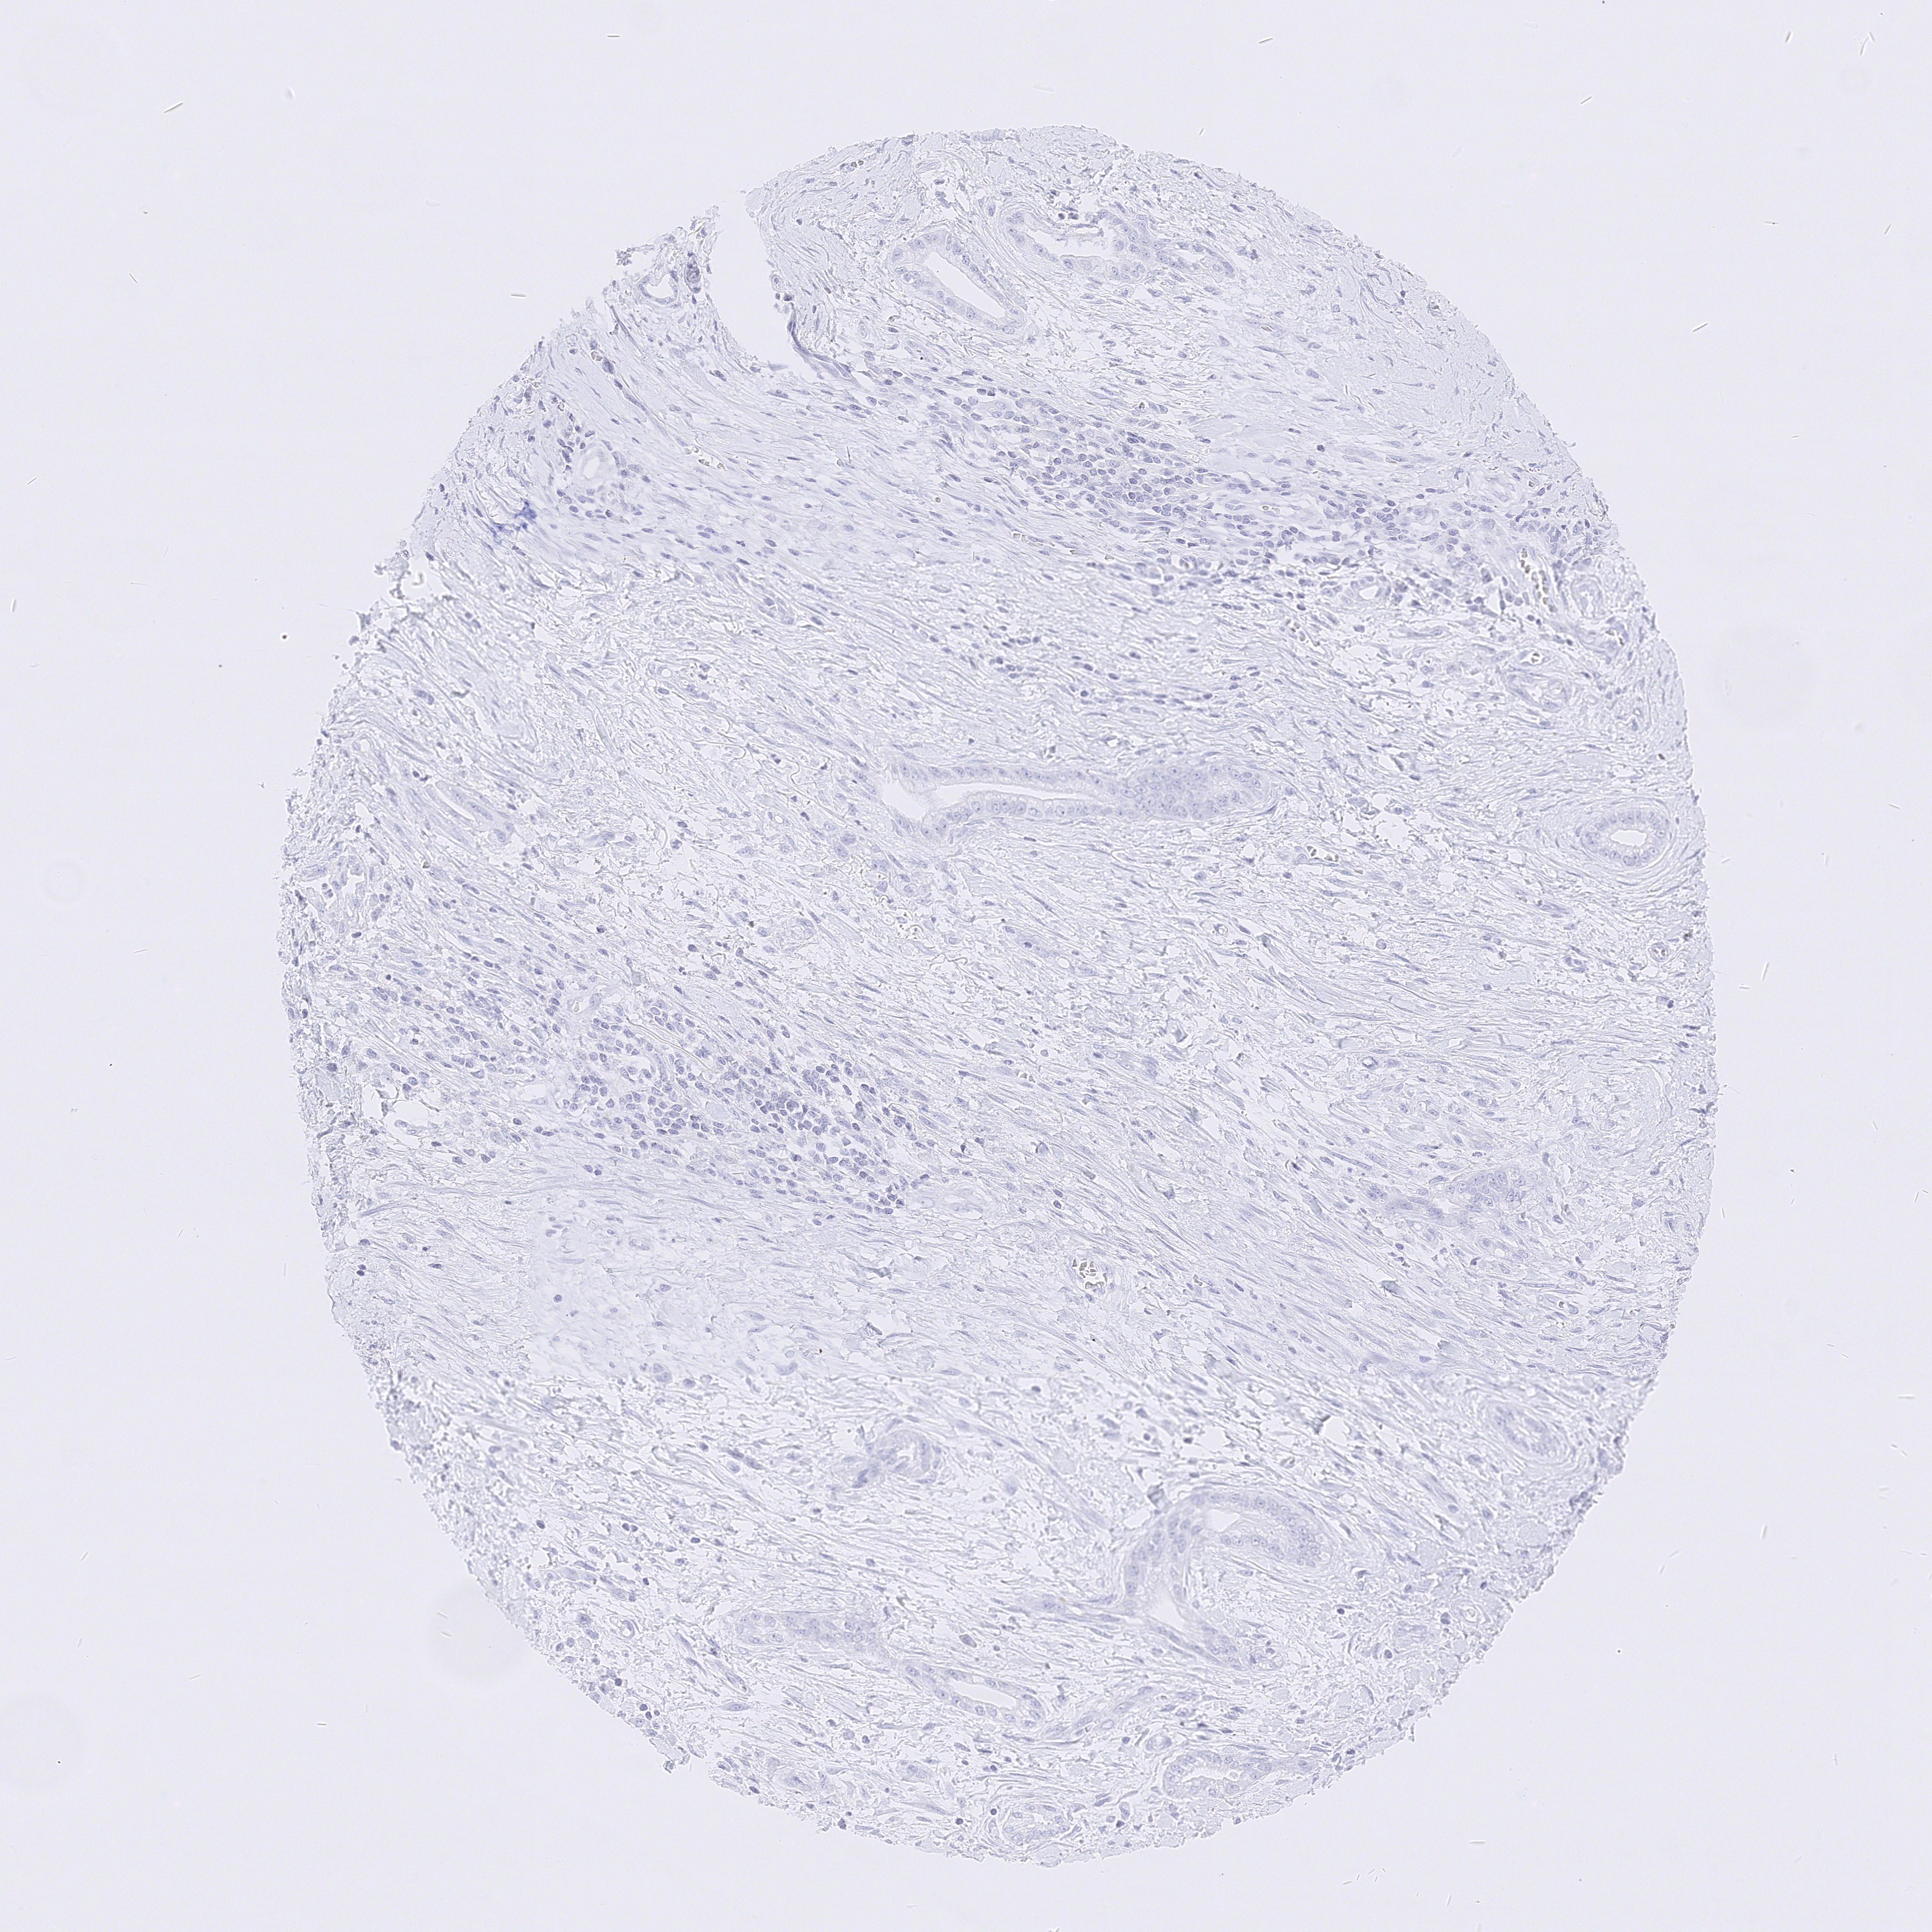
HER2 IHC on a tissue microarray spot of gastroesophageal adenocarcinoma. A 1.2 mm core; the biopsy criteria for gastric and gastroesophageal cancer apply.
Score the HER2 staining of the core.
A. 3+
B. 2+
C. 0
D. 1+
C. 0